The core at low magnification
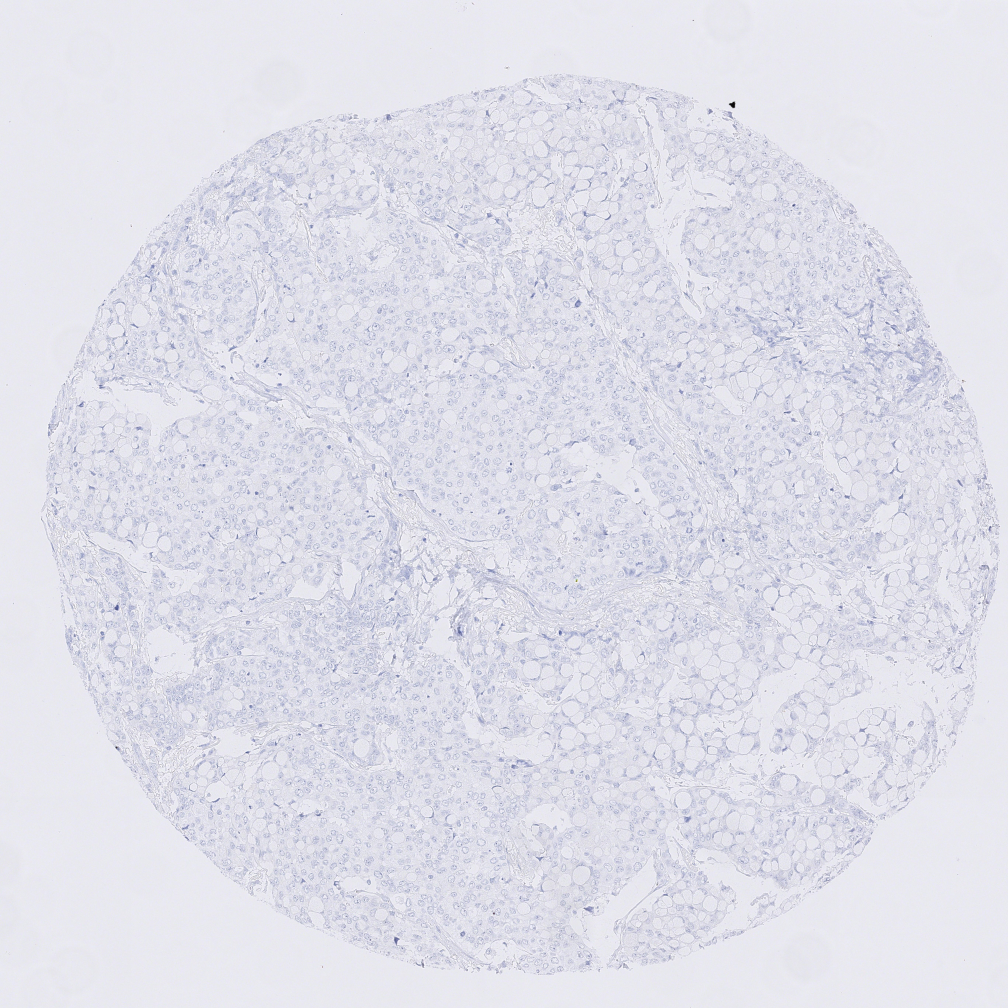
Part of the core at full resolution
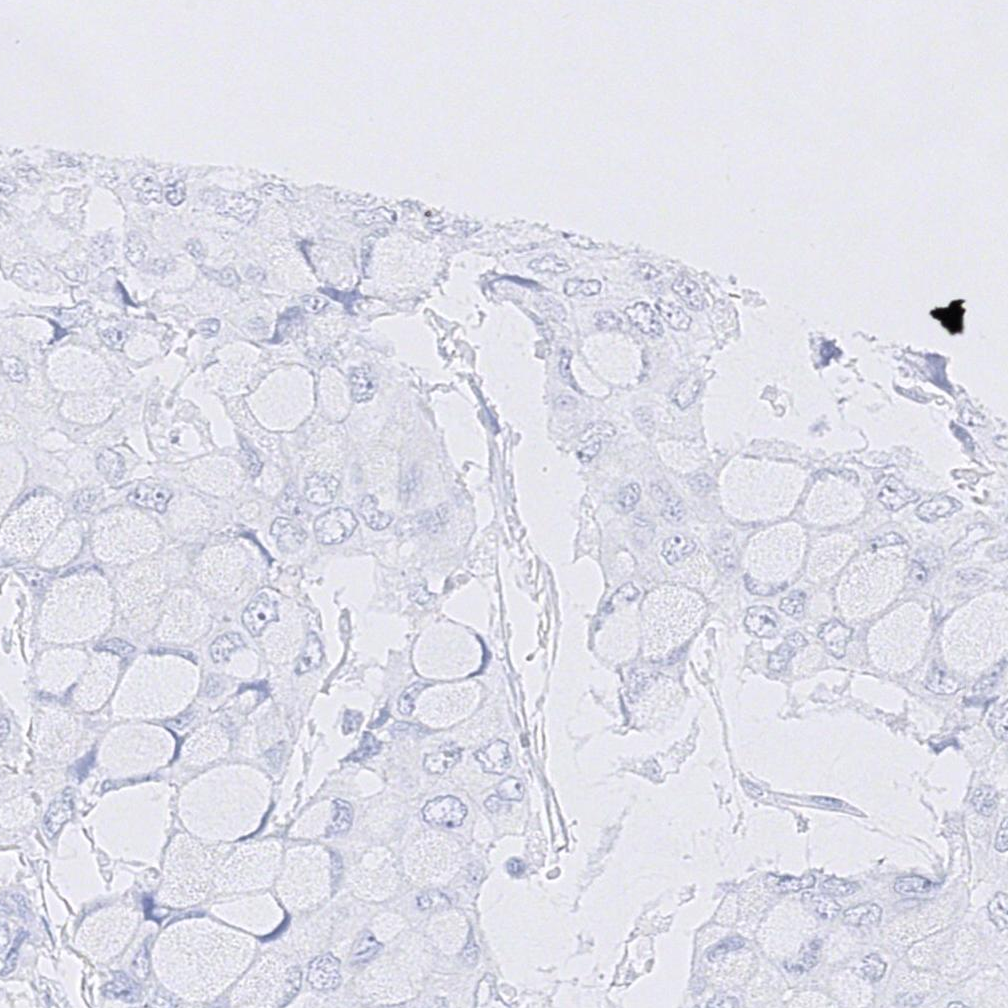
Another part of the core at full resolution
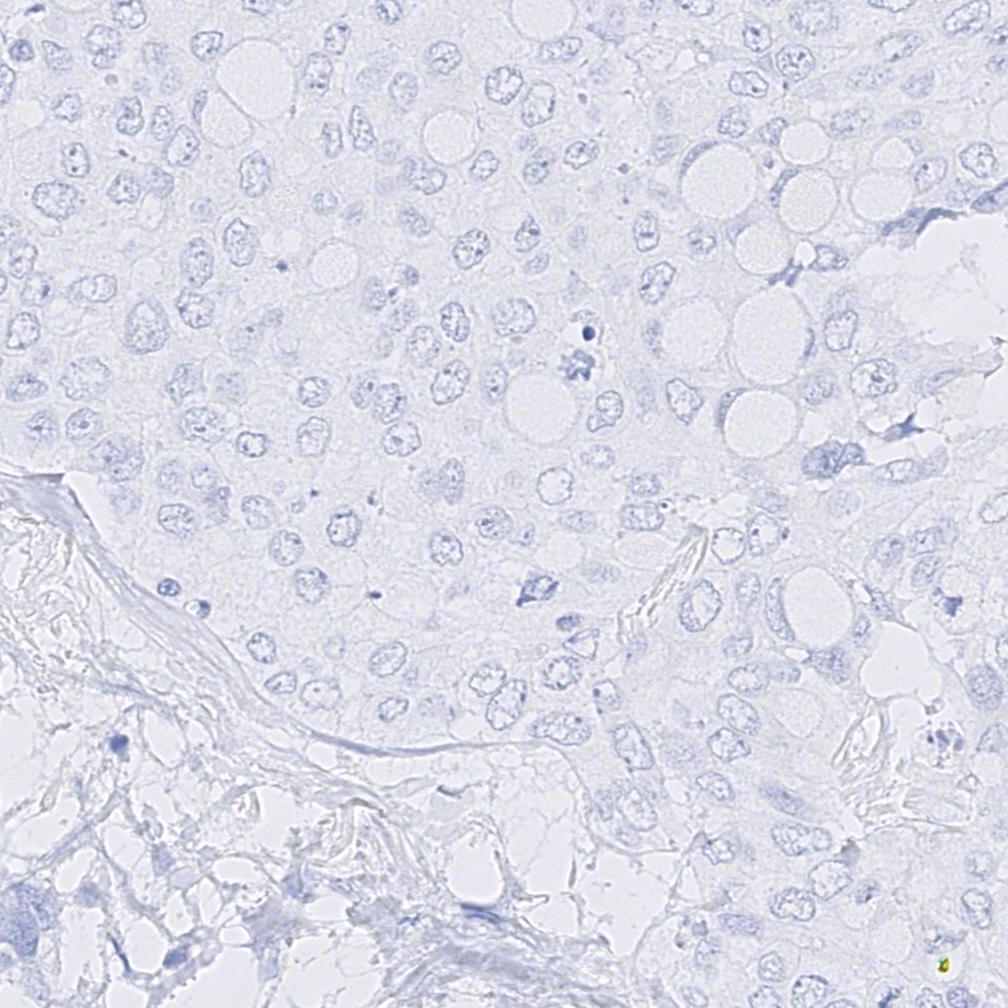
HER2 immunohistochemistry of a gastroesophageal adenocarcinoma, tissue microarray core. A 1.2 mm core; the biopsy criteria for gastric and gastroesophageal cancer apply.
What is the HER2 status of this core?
HER2 status: negative.